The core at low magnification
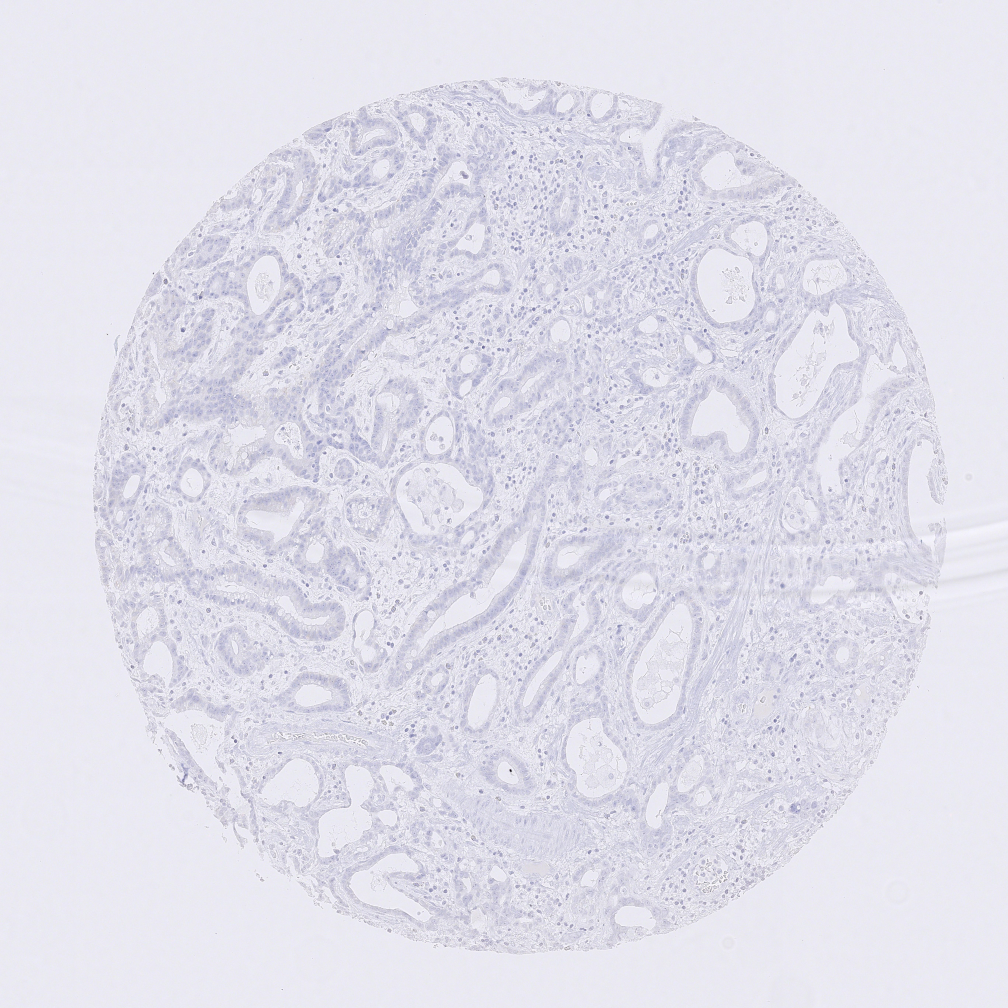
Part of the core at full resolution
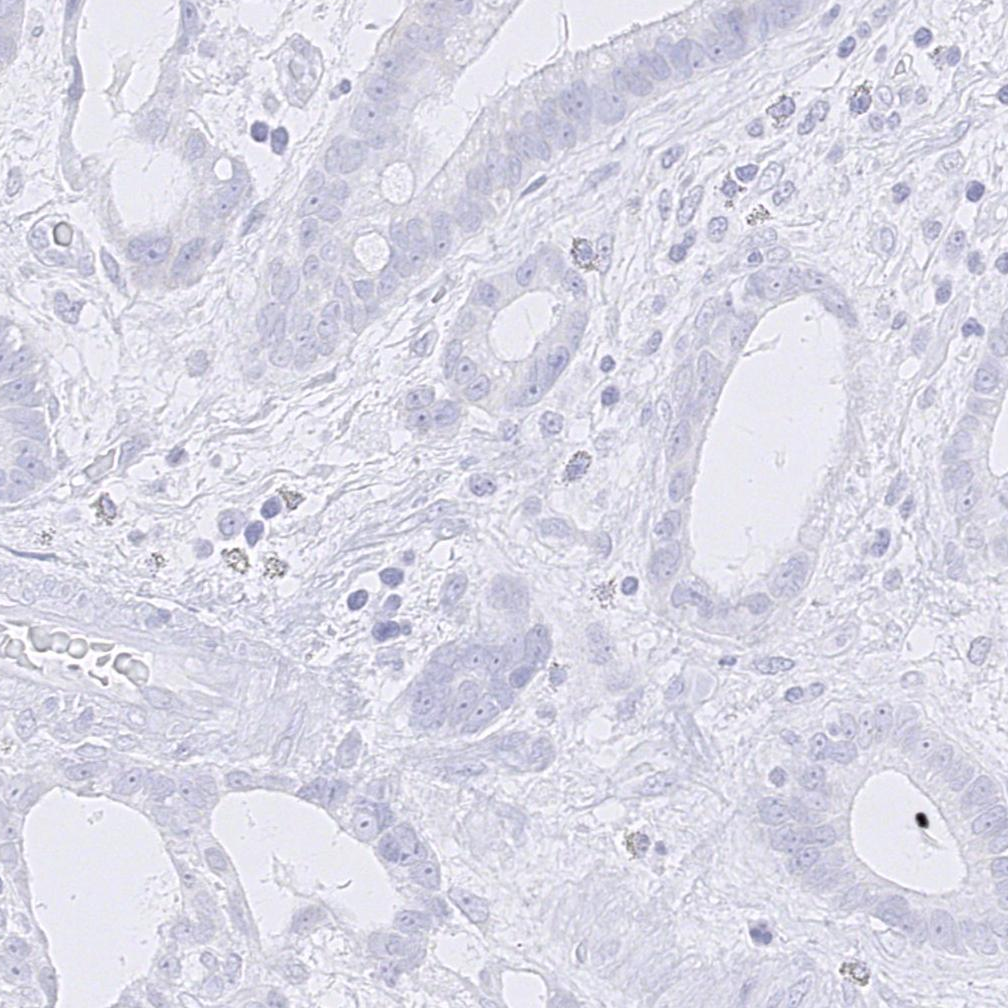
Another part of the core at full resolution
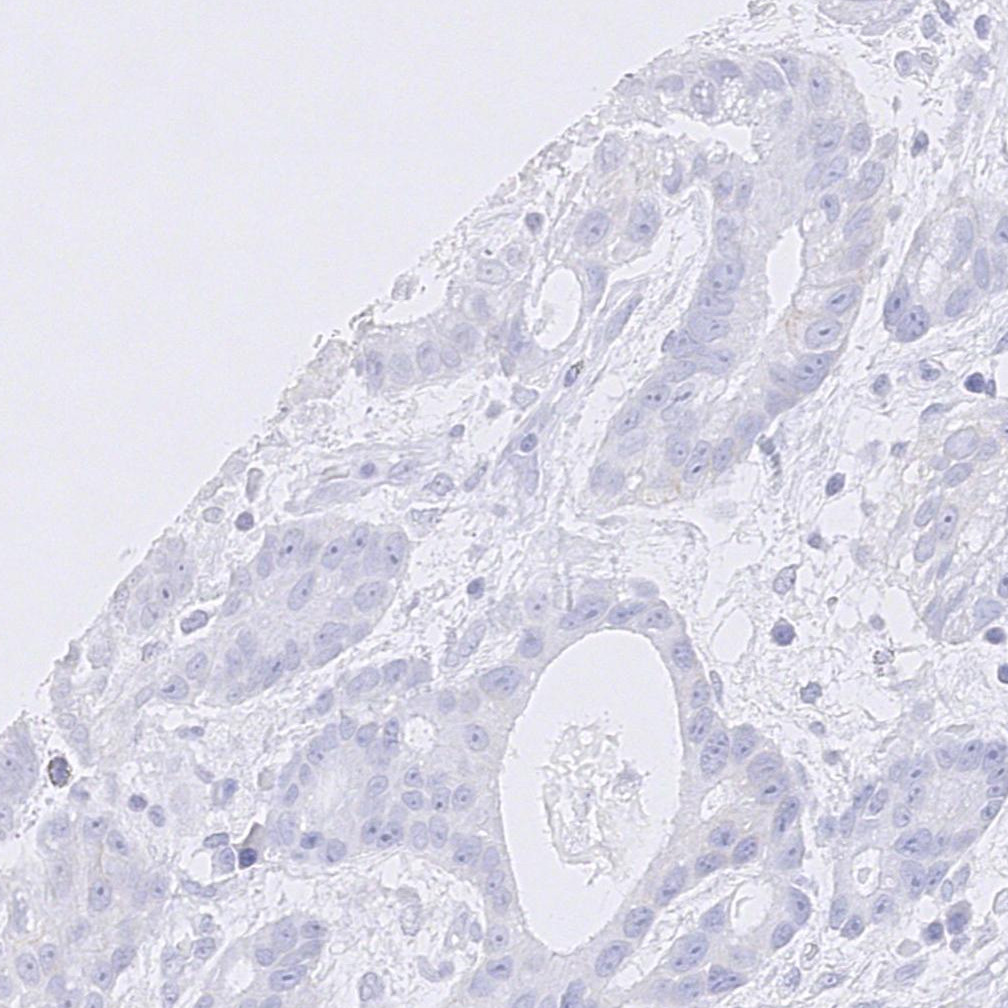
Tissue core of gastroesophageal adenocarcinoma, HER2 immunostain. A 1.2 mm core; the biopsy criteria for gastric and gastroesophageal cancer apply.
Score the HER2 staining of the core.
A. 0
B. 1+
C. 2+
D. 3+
A. 0